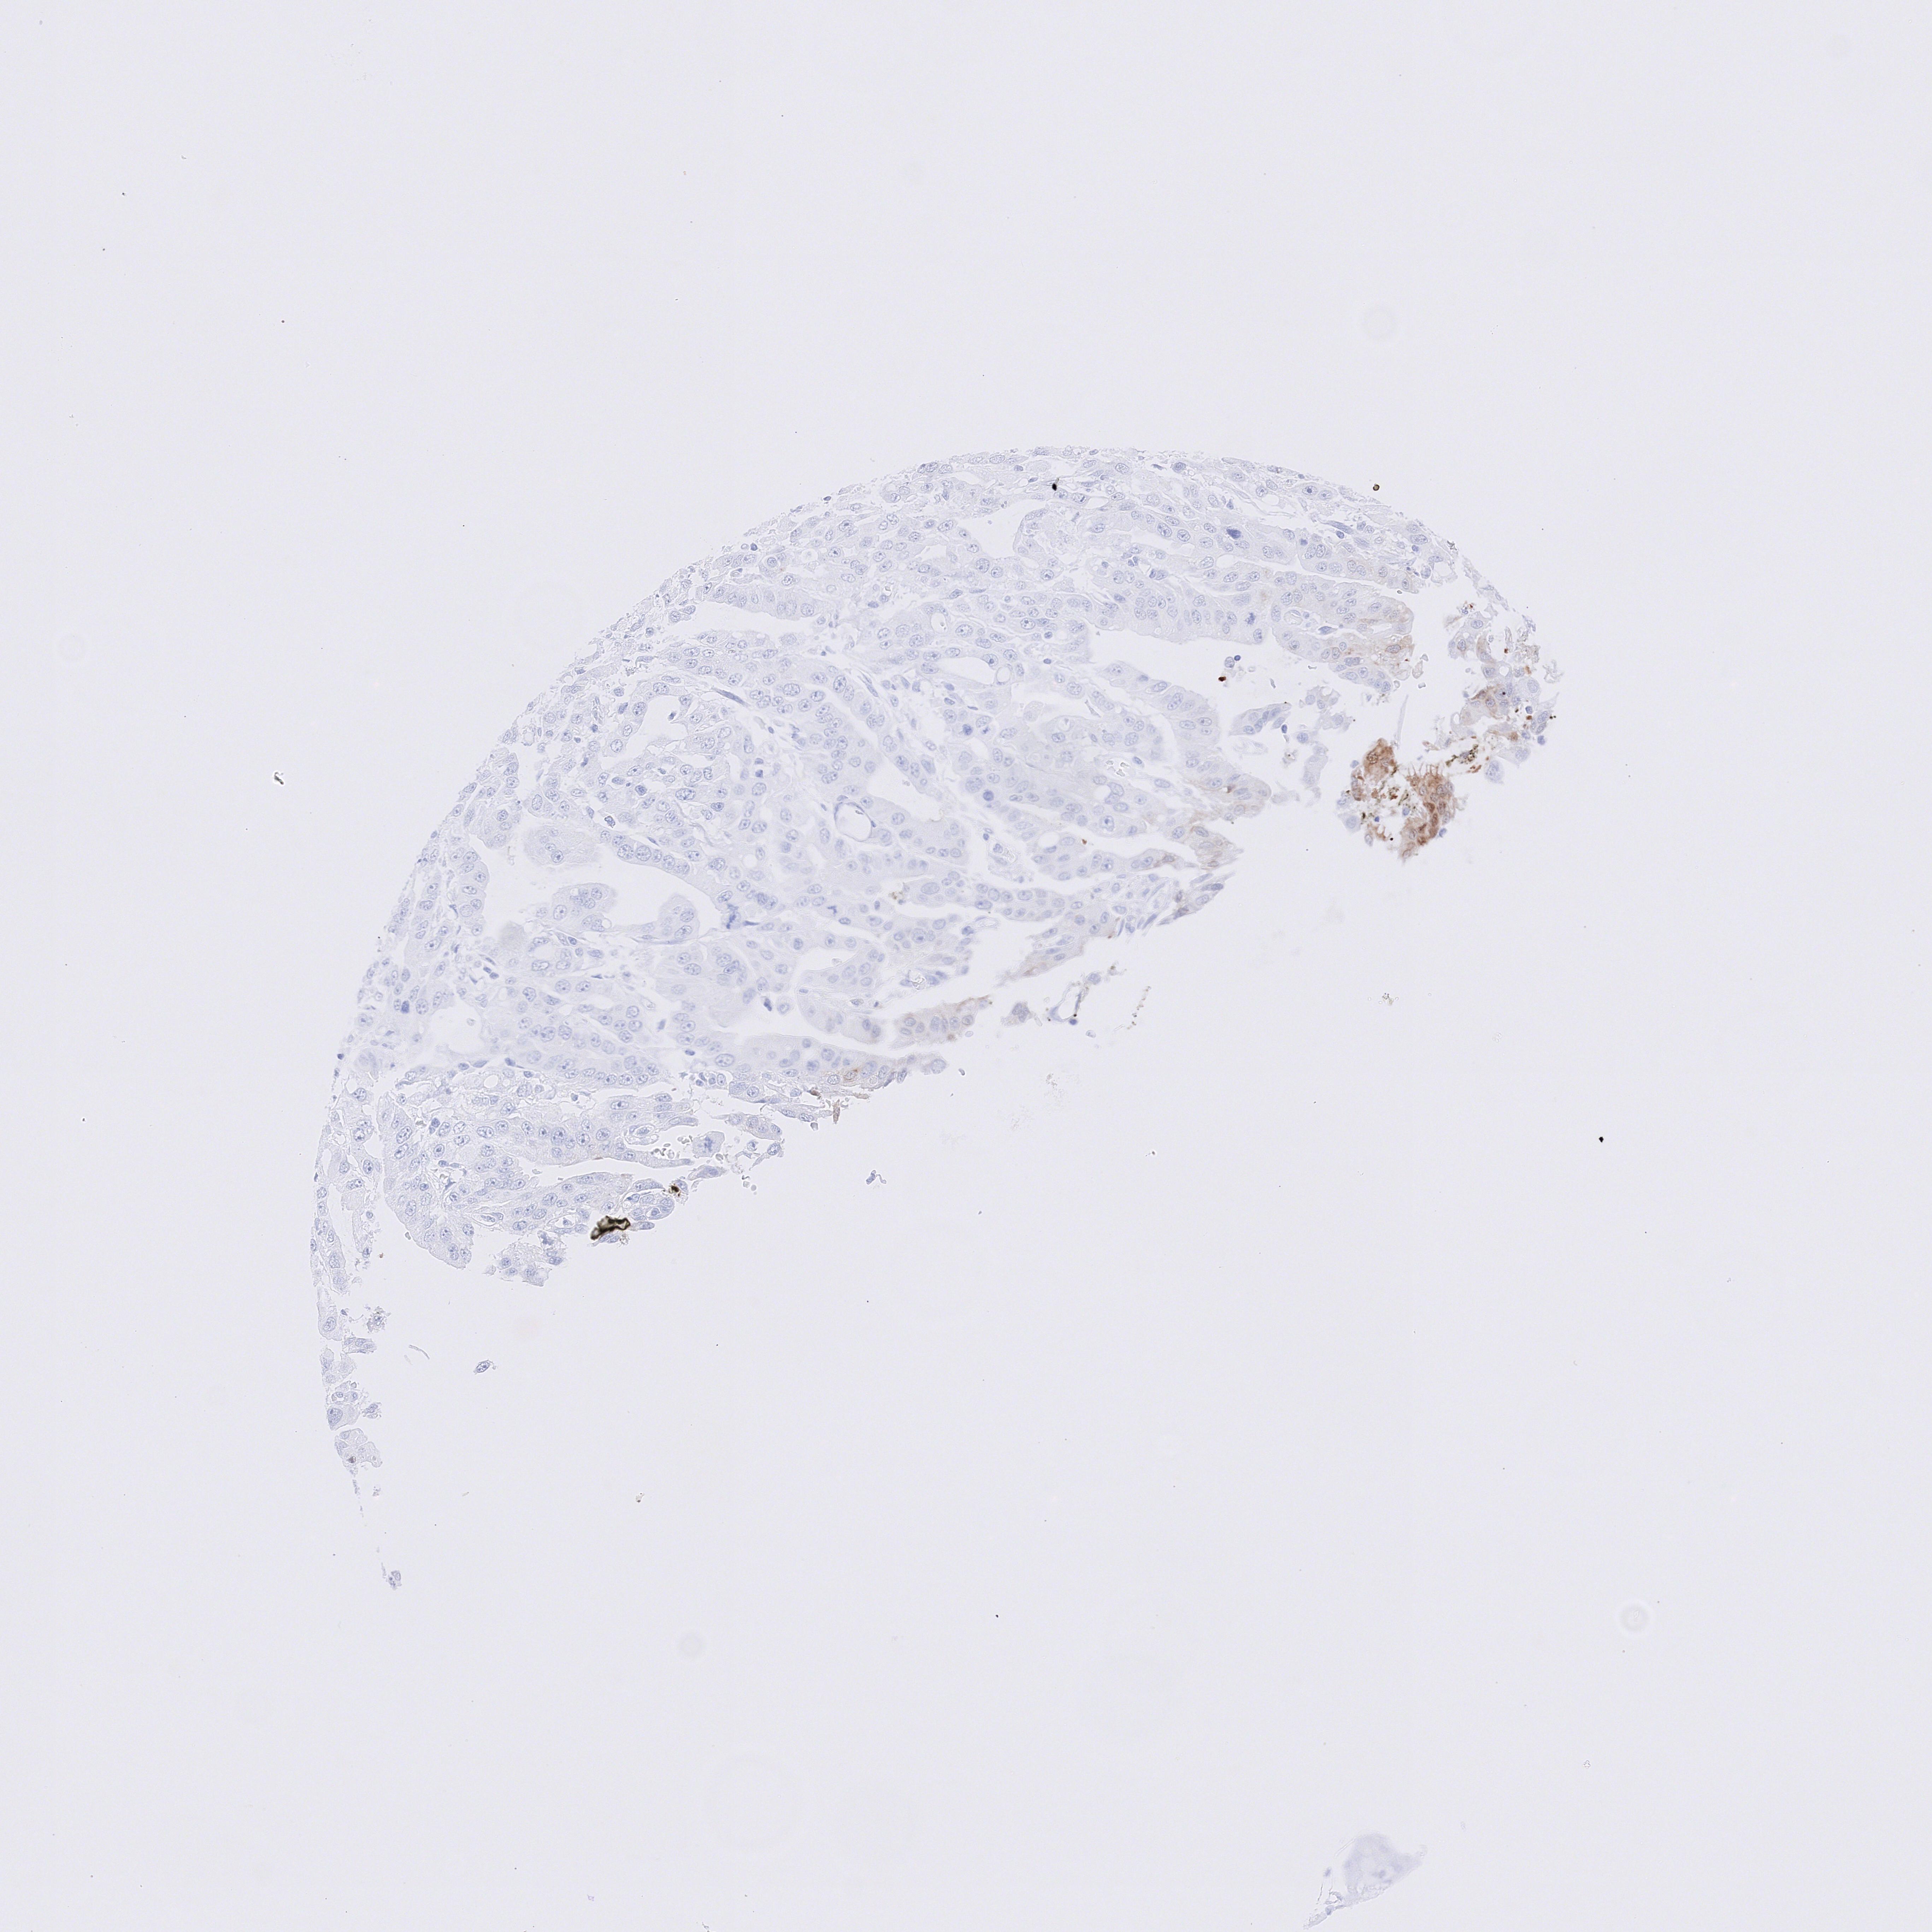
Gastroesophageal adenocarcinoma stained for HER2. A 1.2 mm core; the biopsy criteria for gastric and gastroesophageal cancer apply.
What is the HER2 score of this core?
HER2 score: 0, negative. This score means no membrane staining, or staining in fewer than 5 tumor cells.